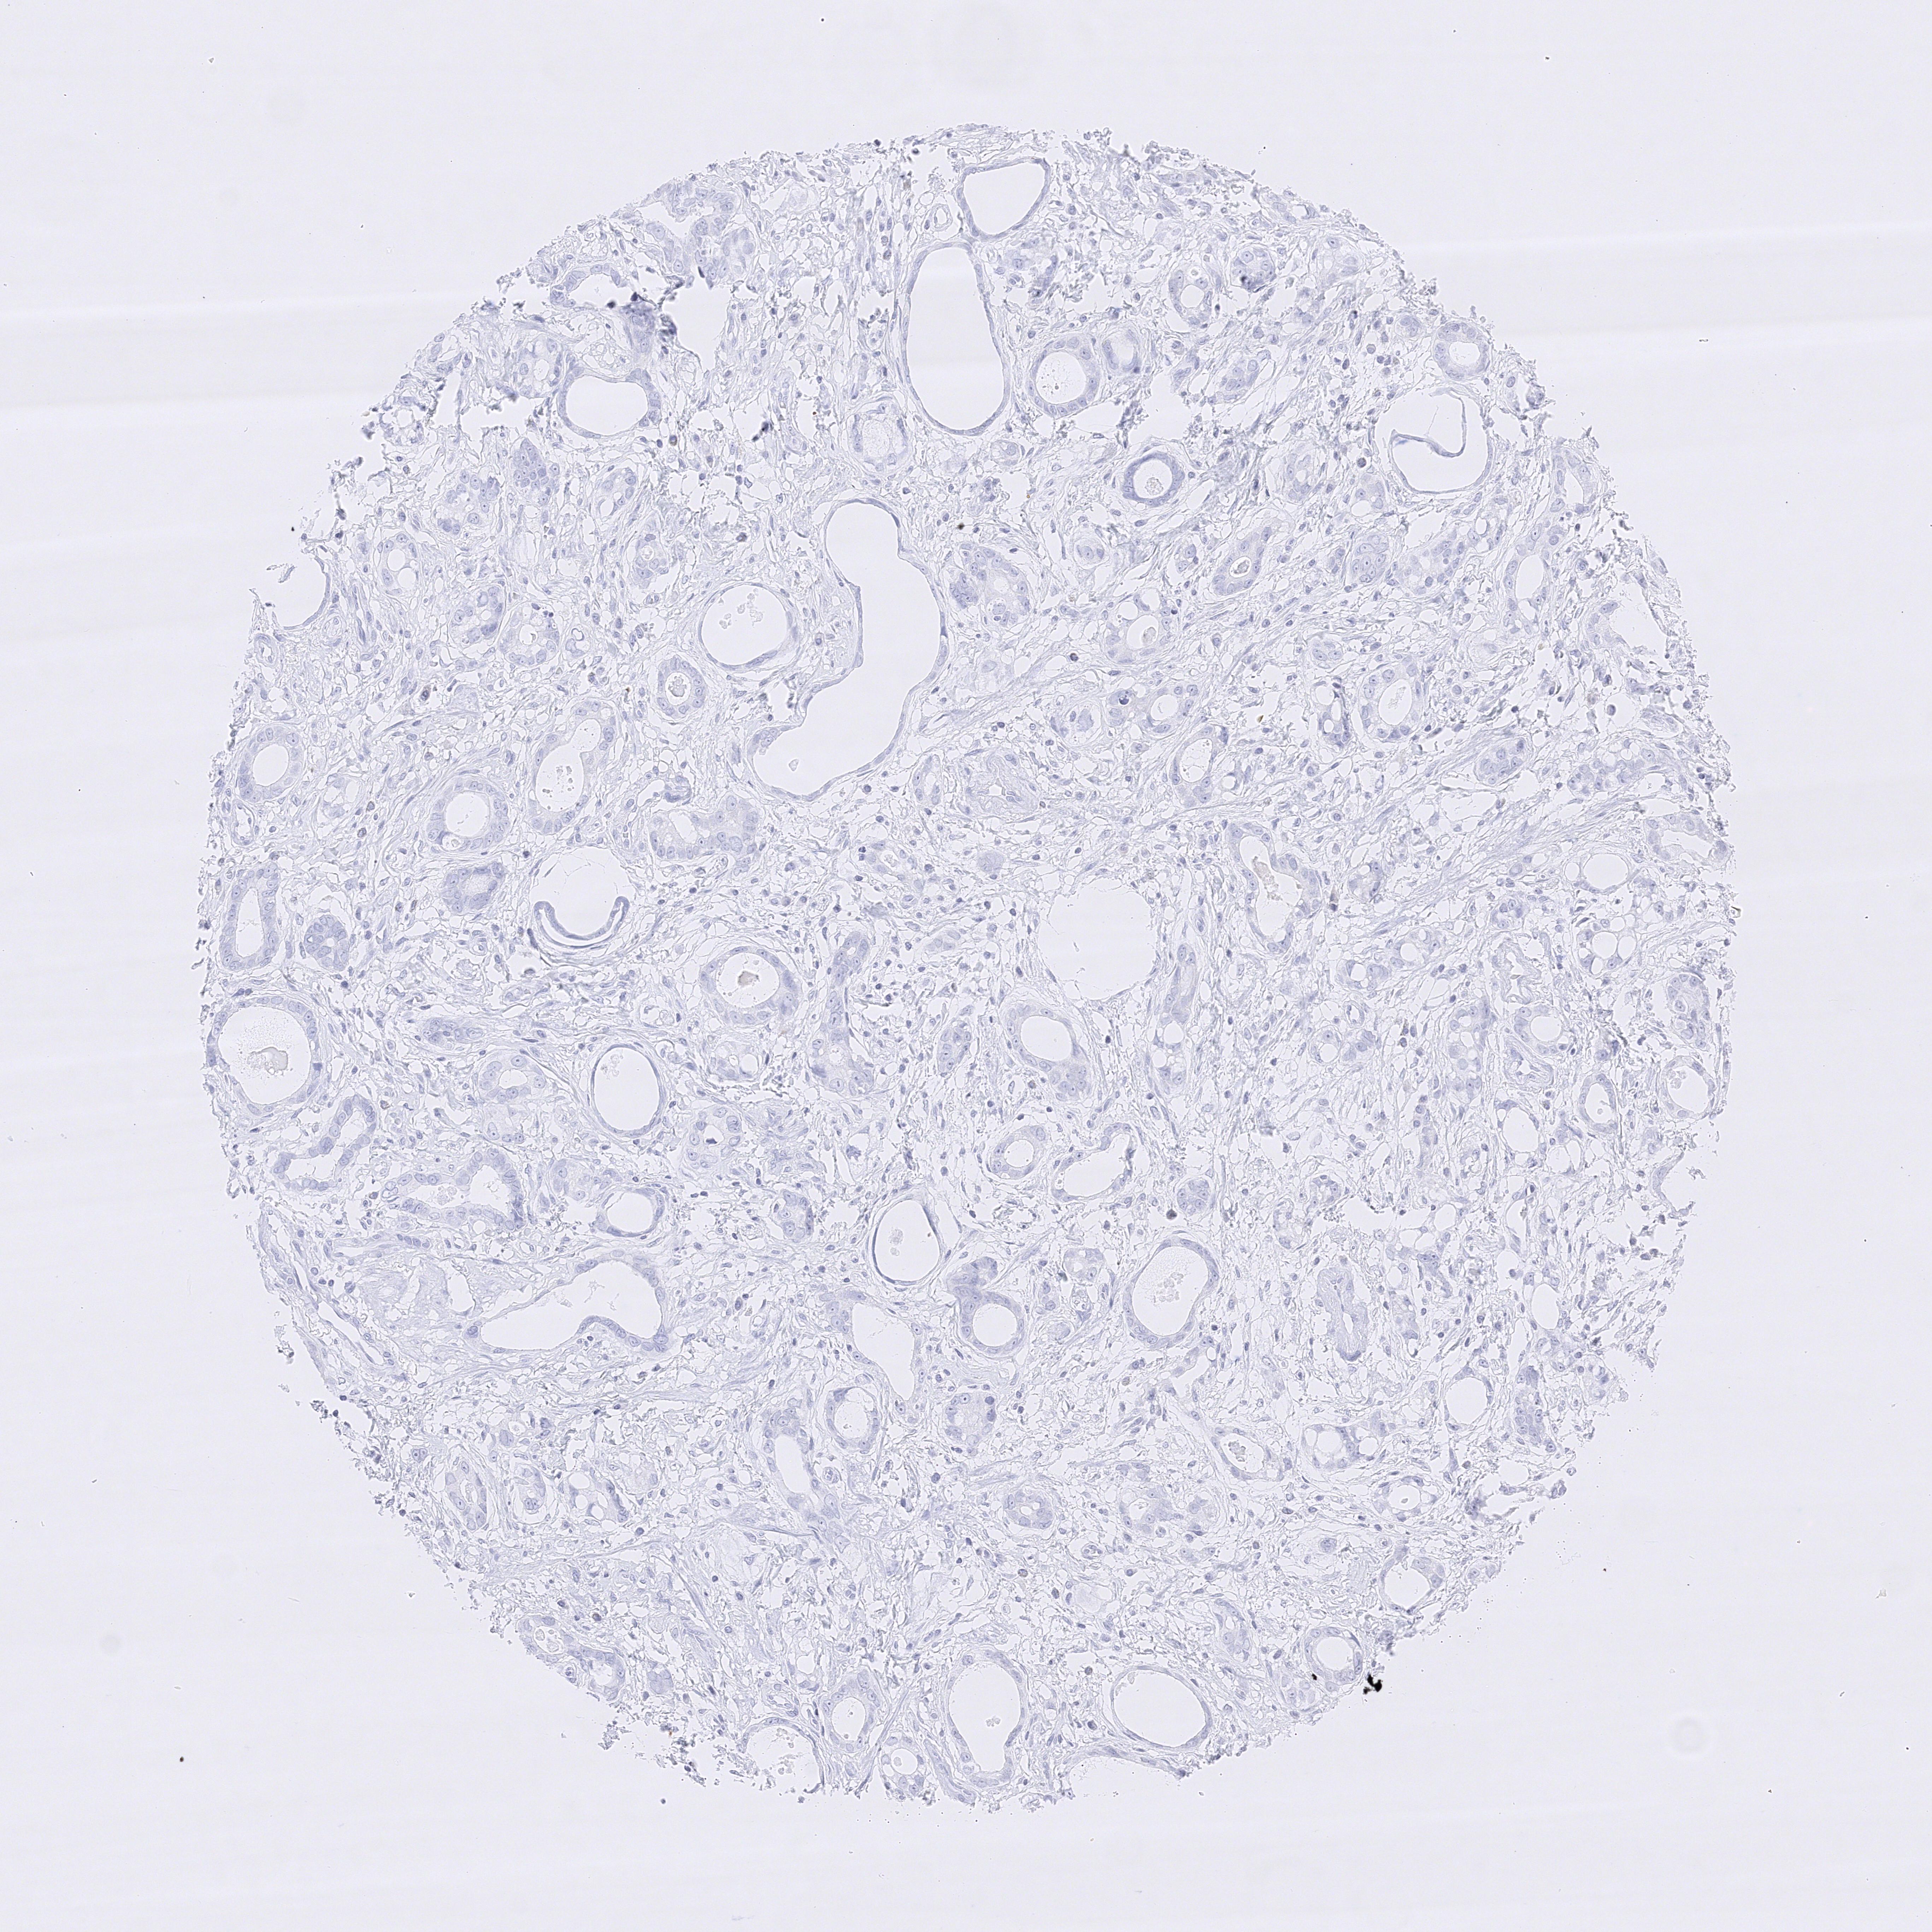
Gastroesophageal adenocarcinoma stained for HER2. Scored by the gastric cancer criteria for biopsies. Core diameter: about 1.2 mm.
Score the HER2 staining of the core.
HER2 score: 0, negative. This score means no membrane staining, or staining in fewer than 5 tumor cells.